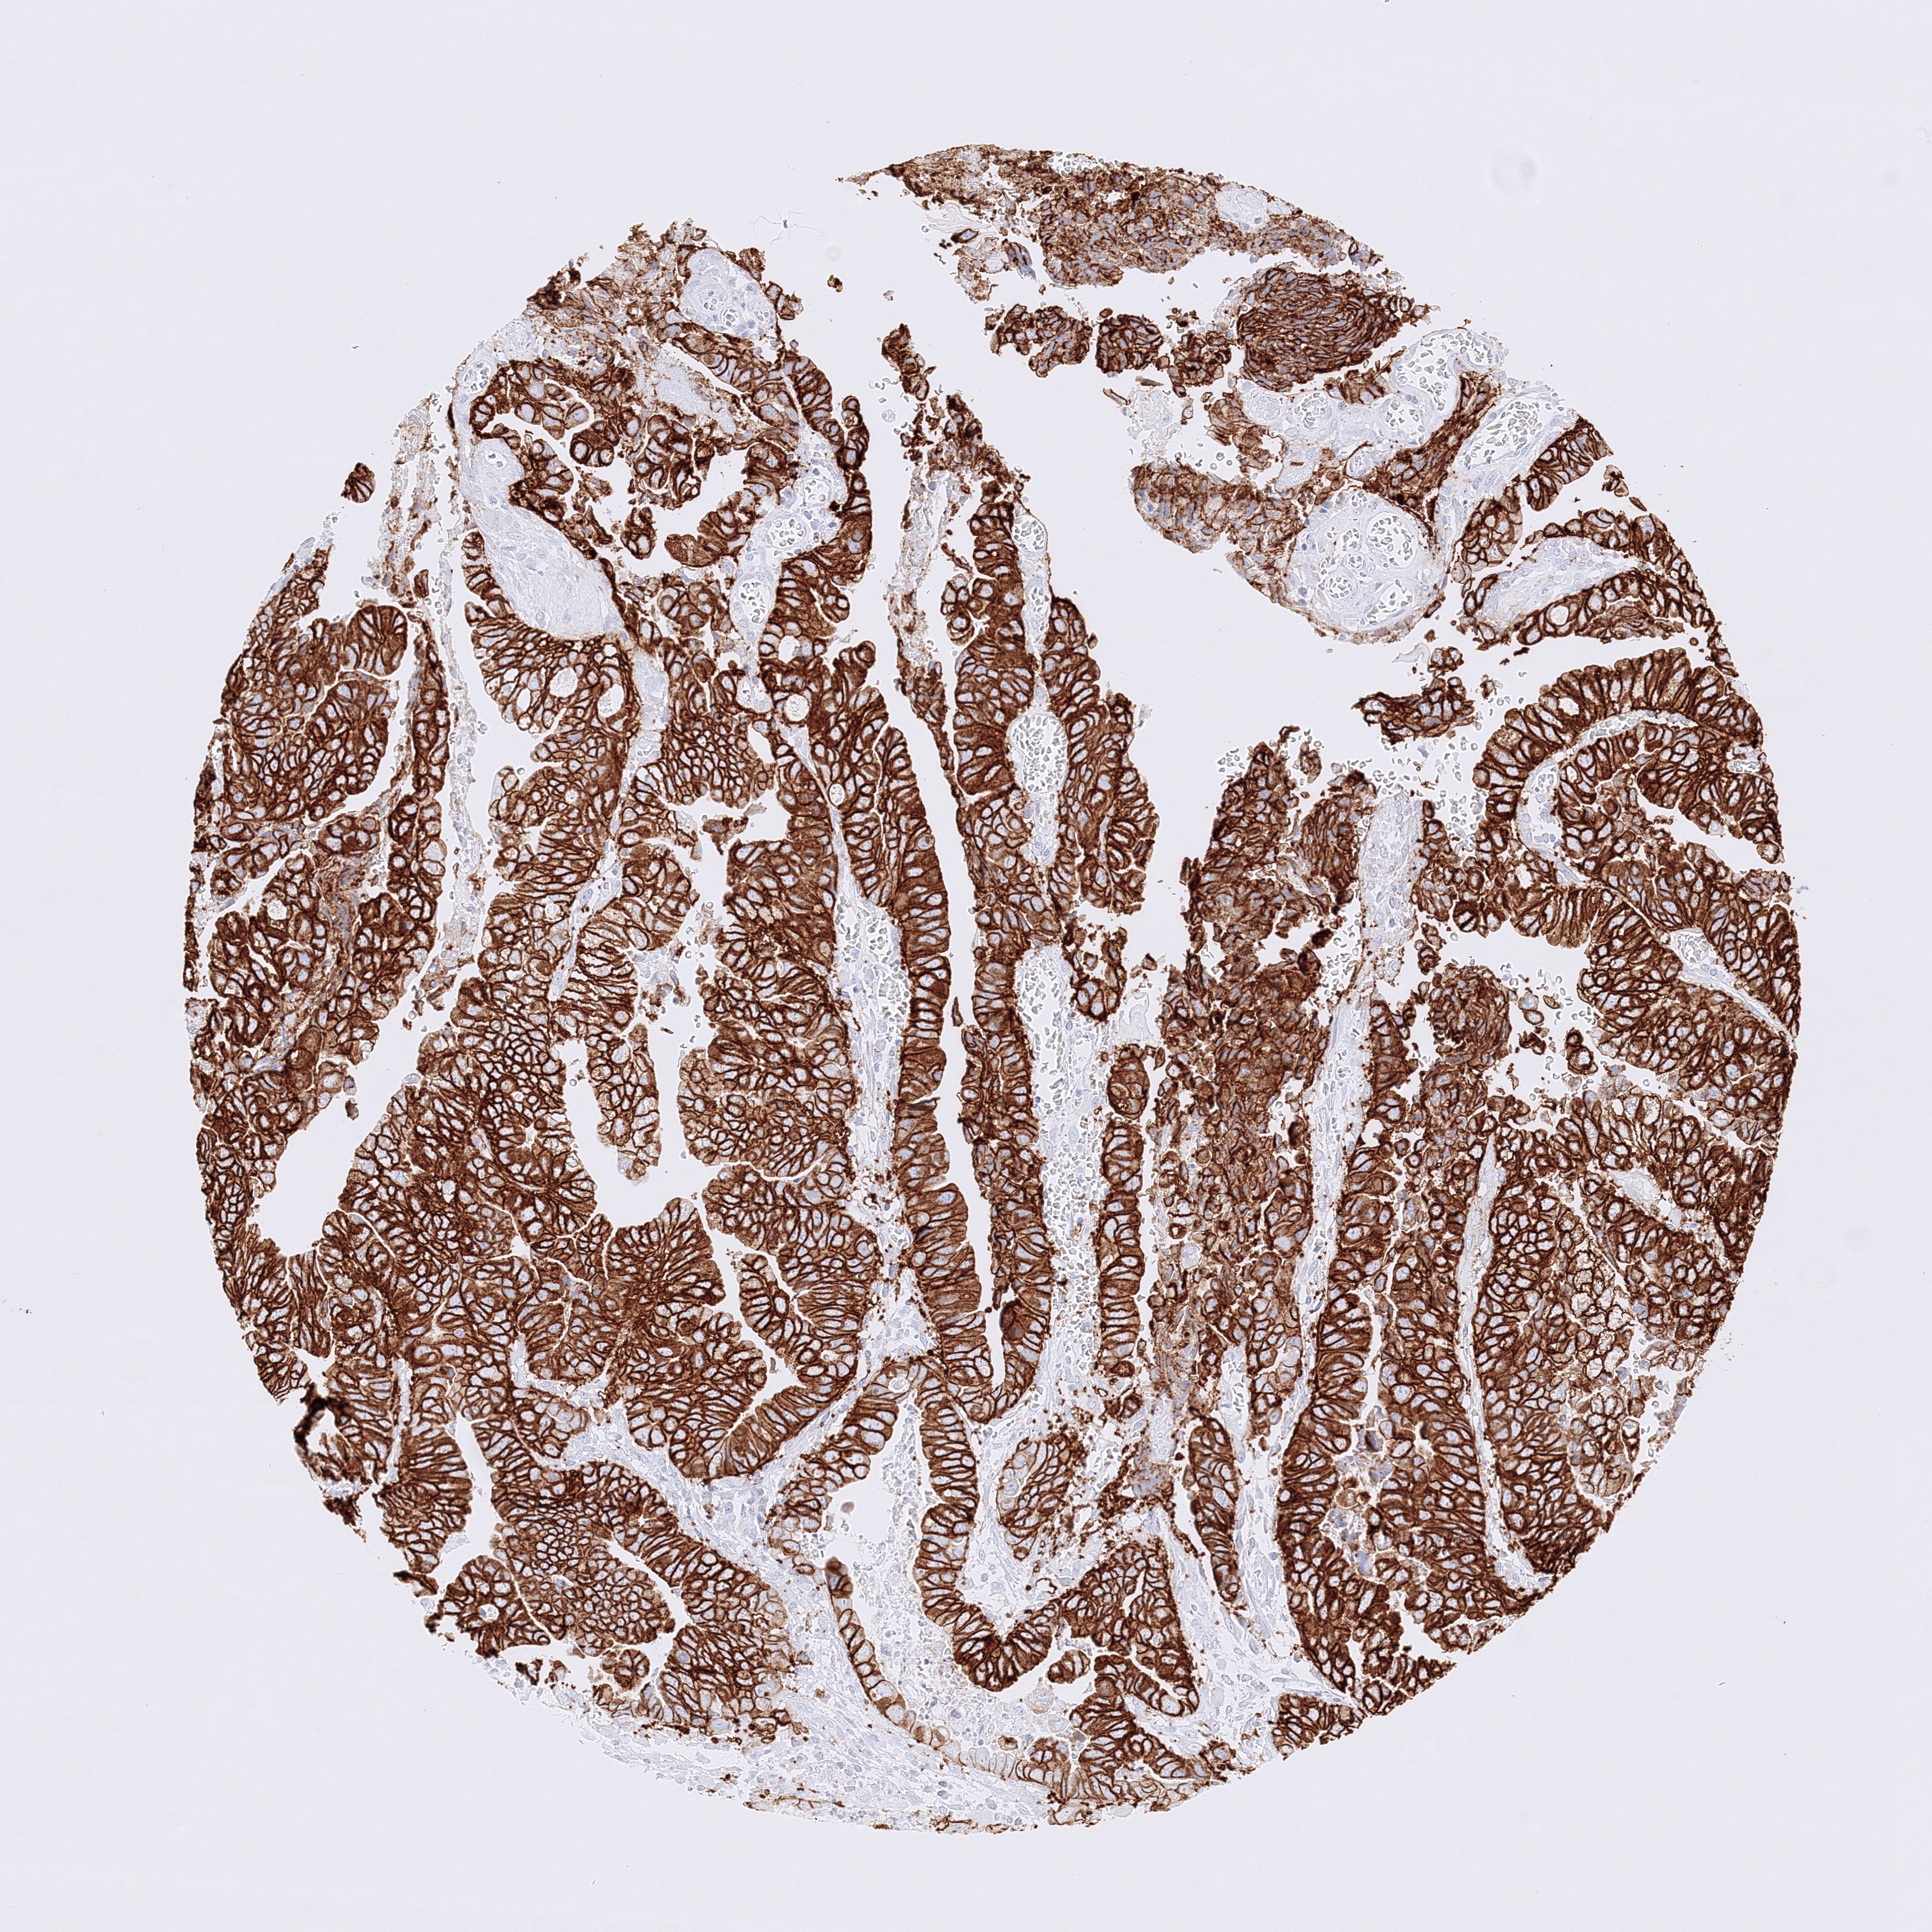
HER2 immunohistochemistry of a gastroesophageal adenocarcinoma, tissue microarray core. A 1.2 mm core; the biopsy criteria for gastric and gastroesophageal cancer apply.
Positive for HER2 by immunohistochemistry (score 3+).